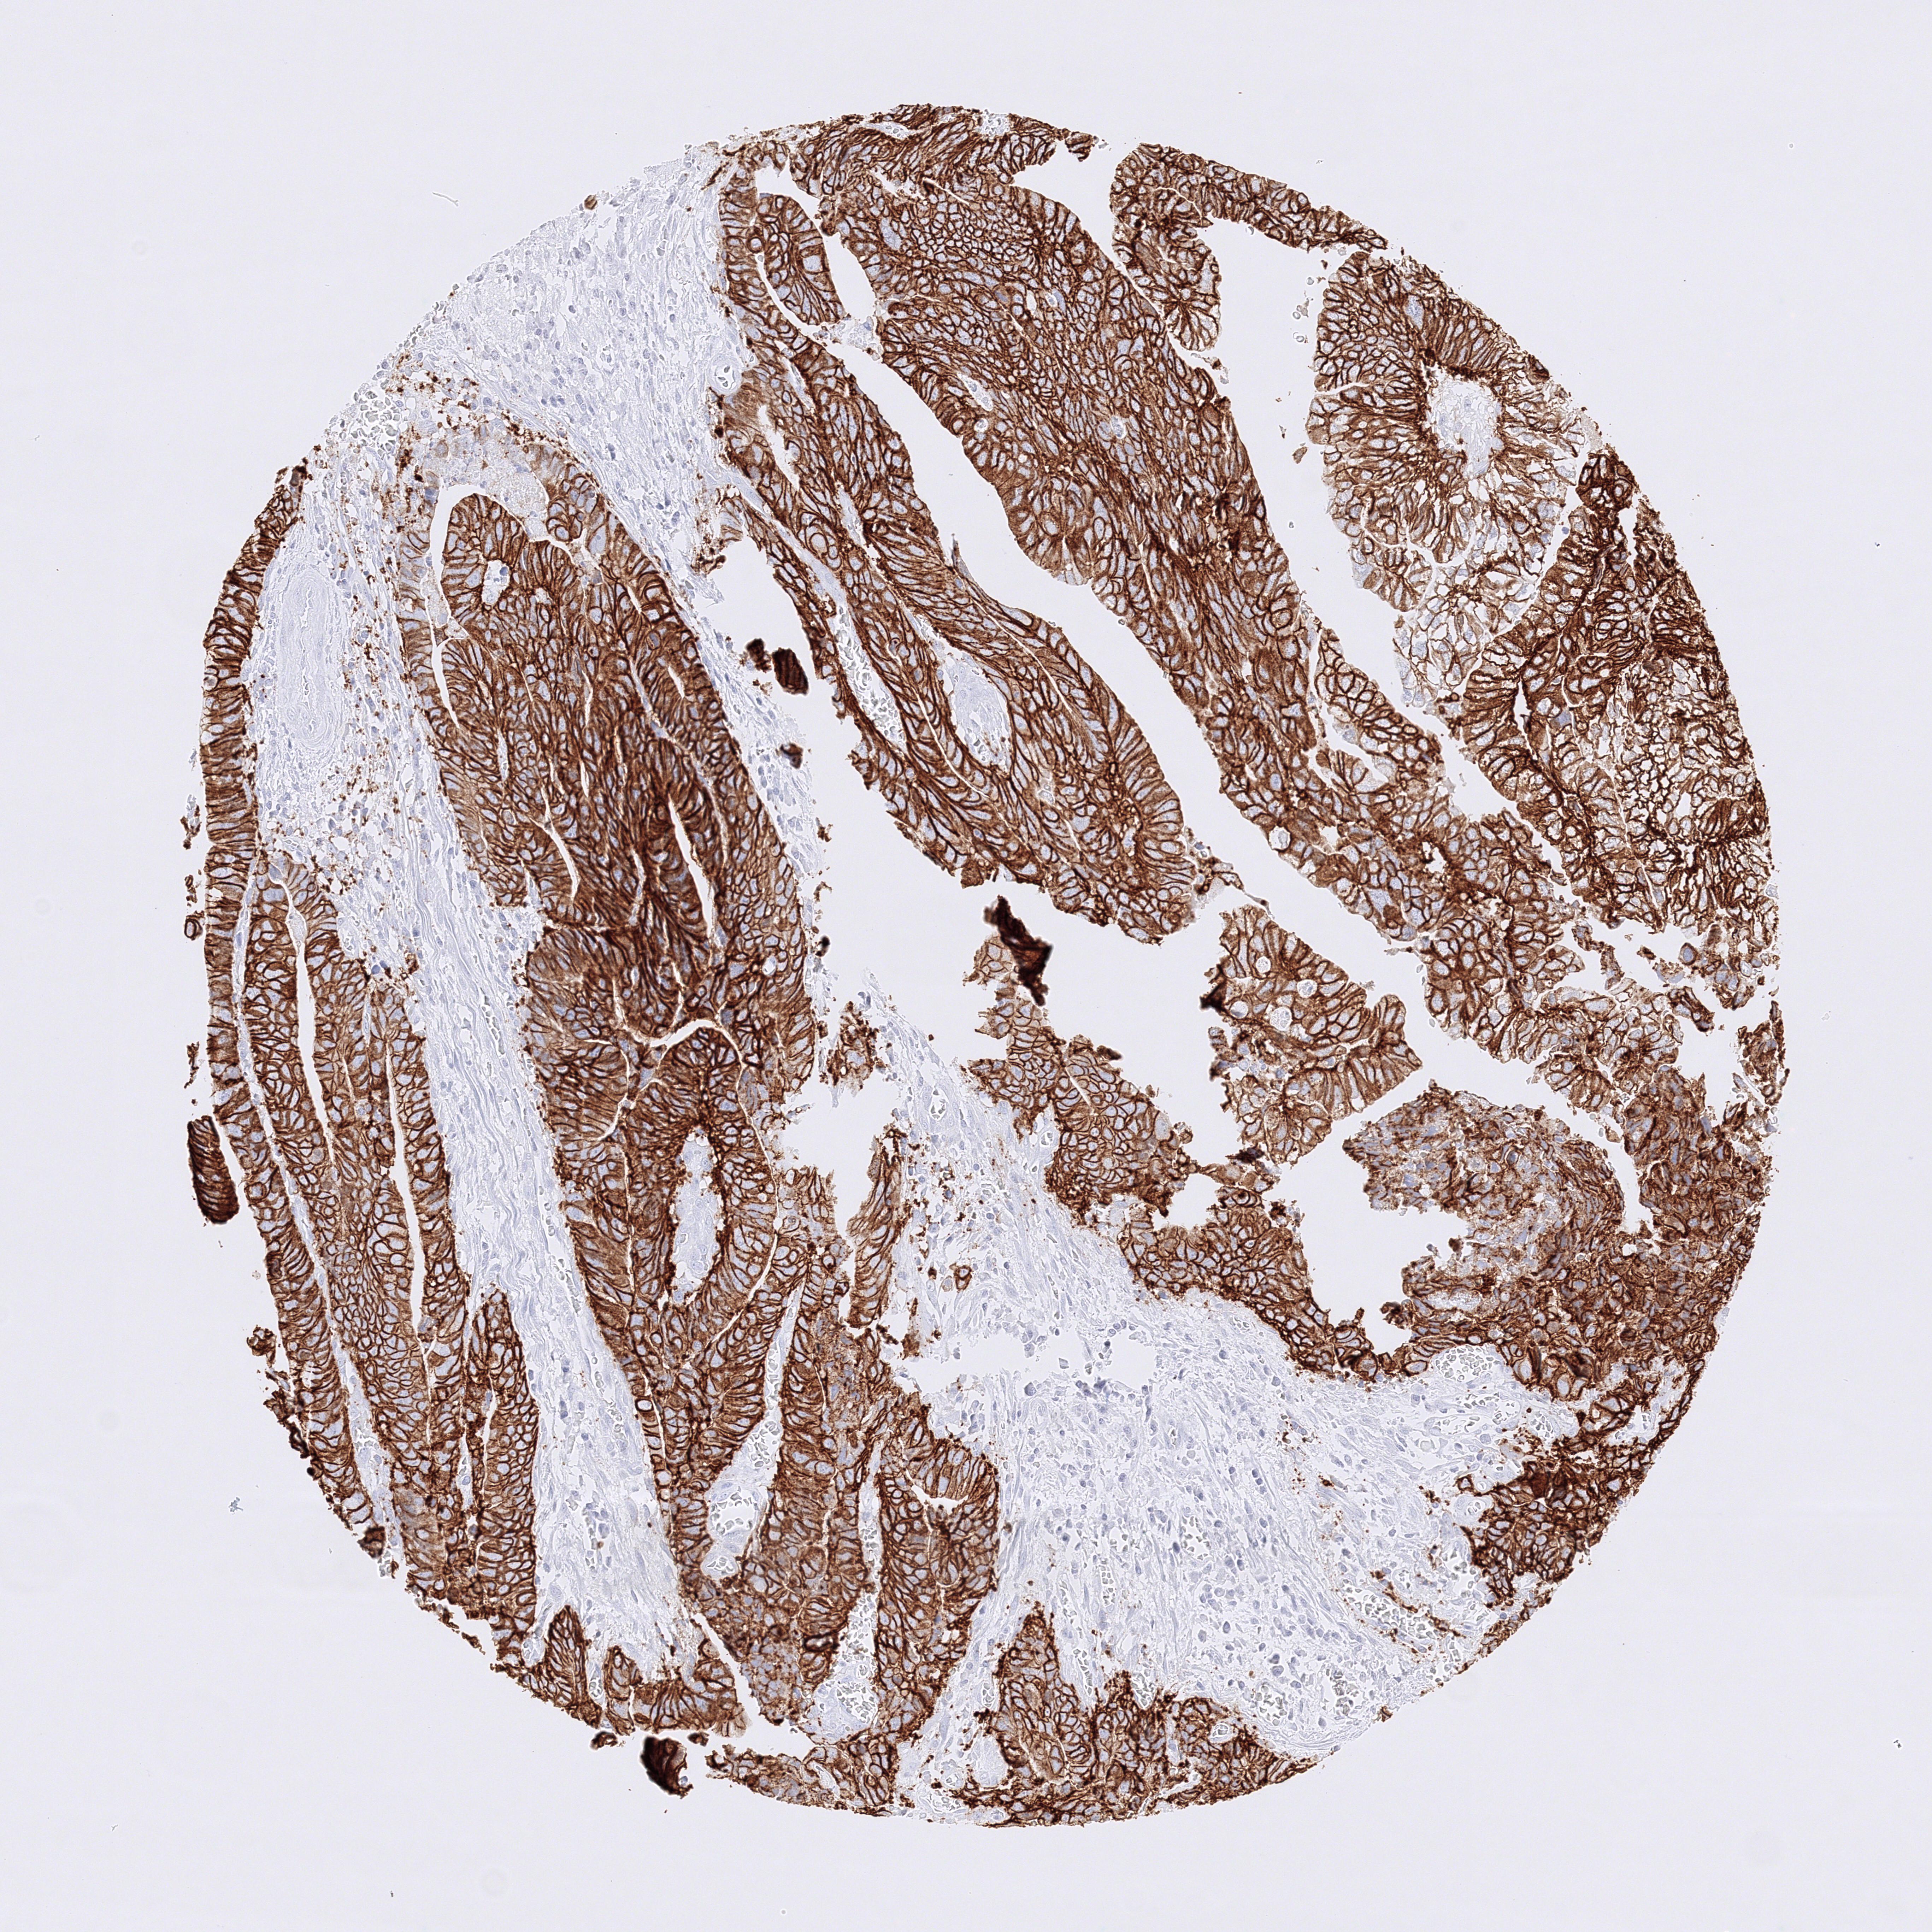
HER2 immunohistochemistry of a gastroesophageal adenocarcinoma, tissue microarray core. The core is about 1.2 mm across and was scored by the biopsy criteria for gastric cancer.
IHC score: 3+
Interpretation: positive